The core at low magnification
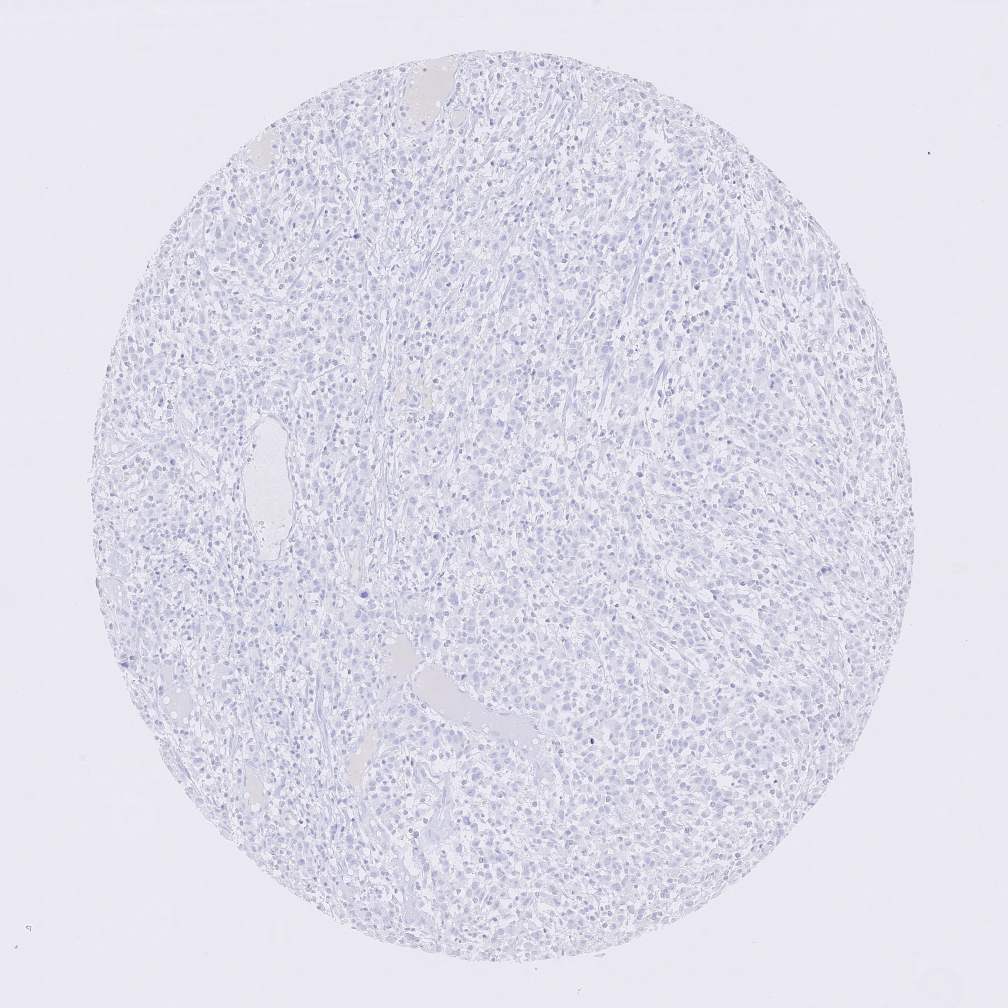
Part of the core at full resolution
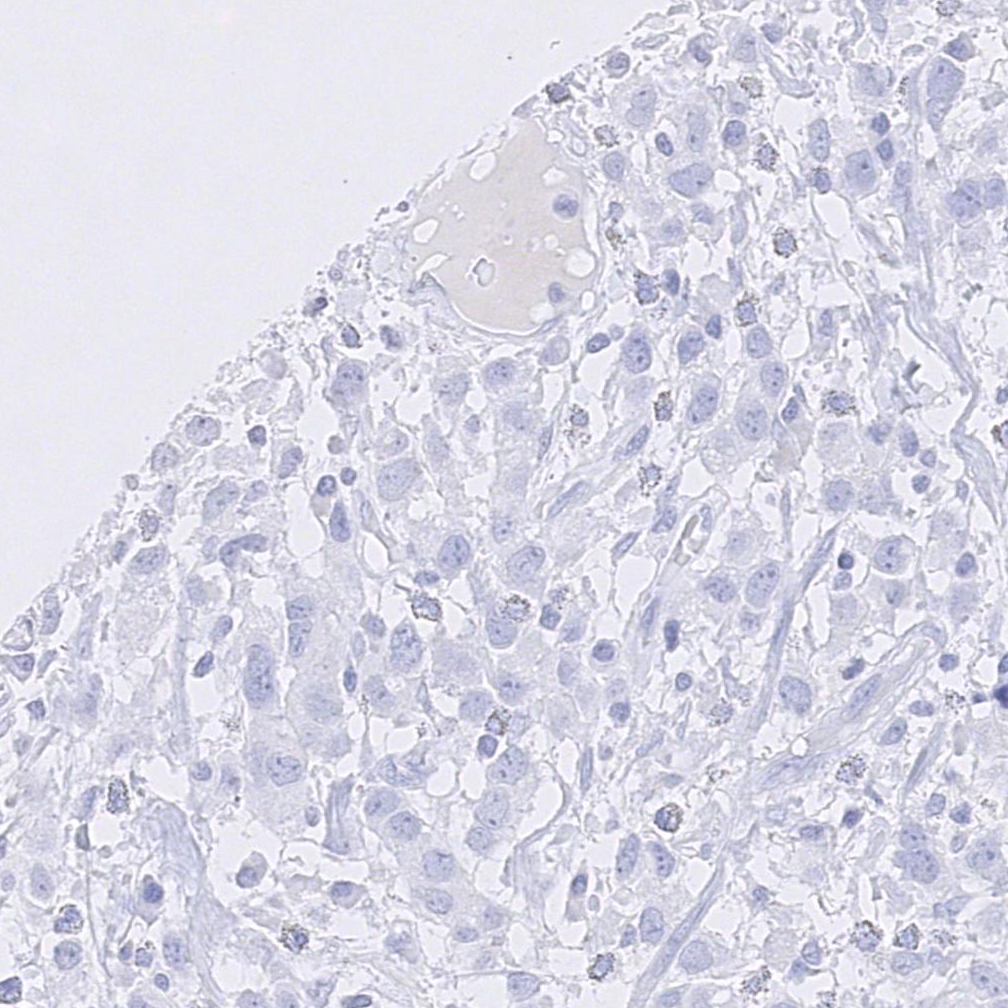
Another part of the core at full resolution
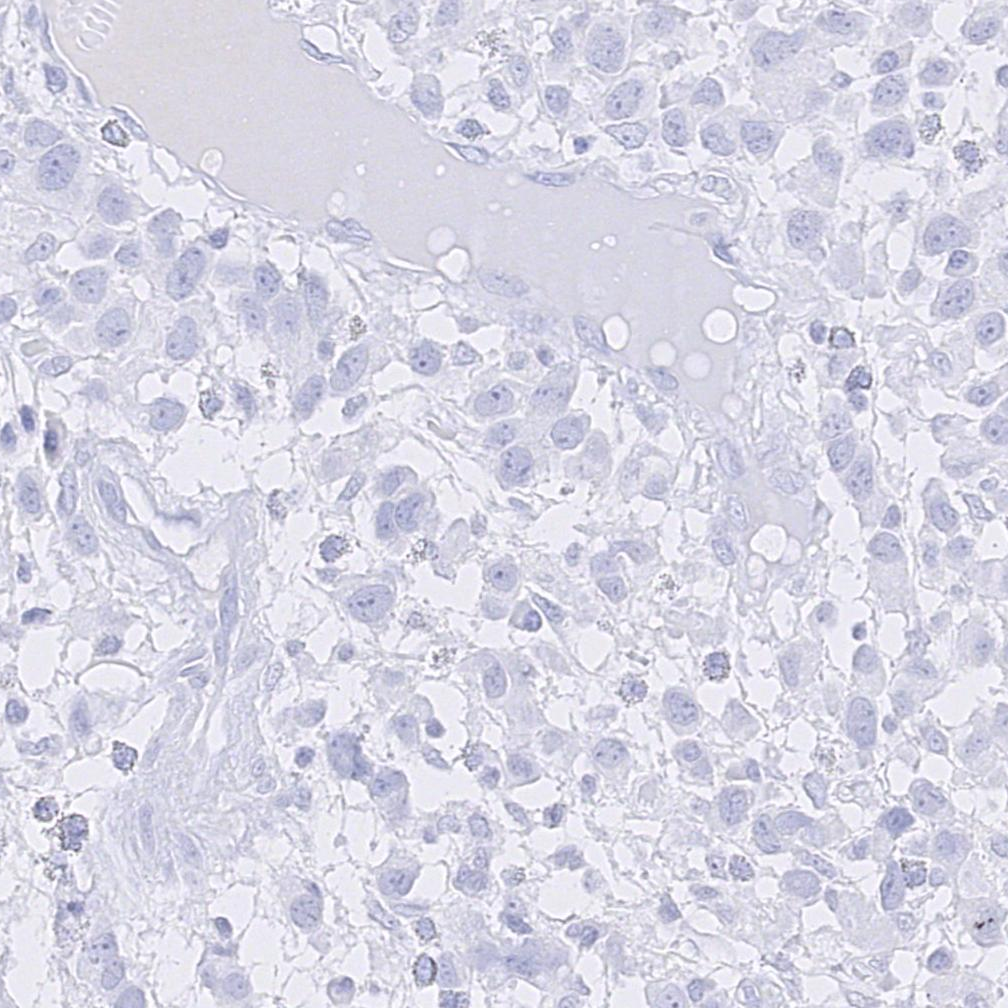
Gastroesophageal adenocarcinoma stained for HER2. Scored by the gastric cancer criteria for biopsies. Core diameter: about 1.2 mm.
Score 0, which is negative.